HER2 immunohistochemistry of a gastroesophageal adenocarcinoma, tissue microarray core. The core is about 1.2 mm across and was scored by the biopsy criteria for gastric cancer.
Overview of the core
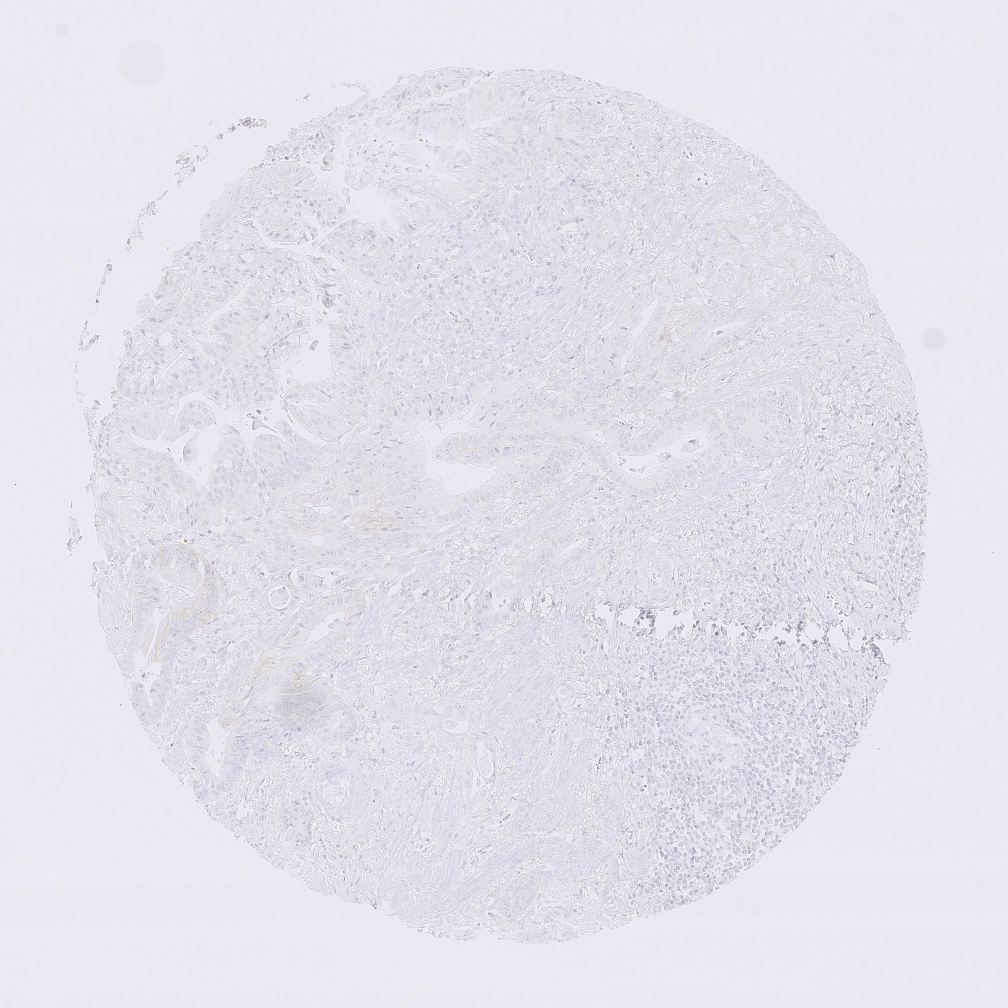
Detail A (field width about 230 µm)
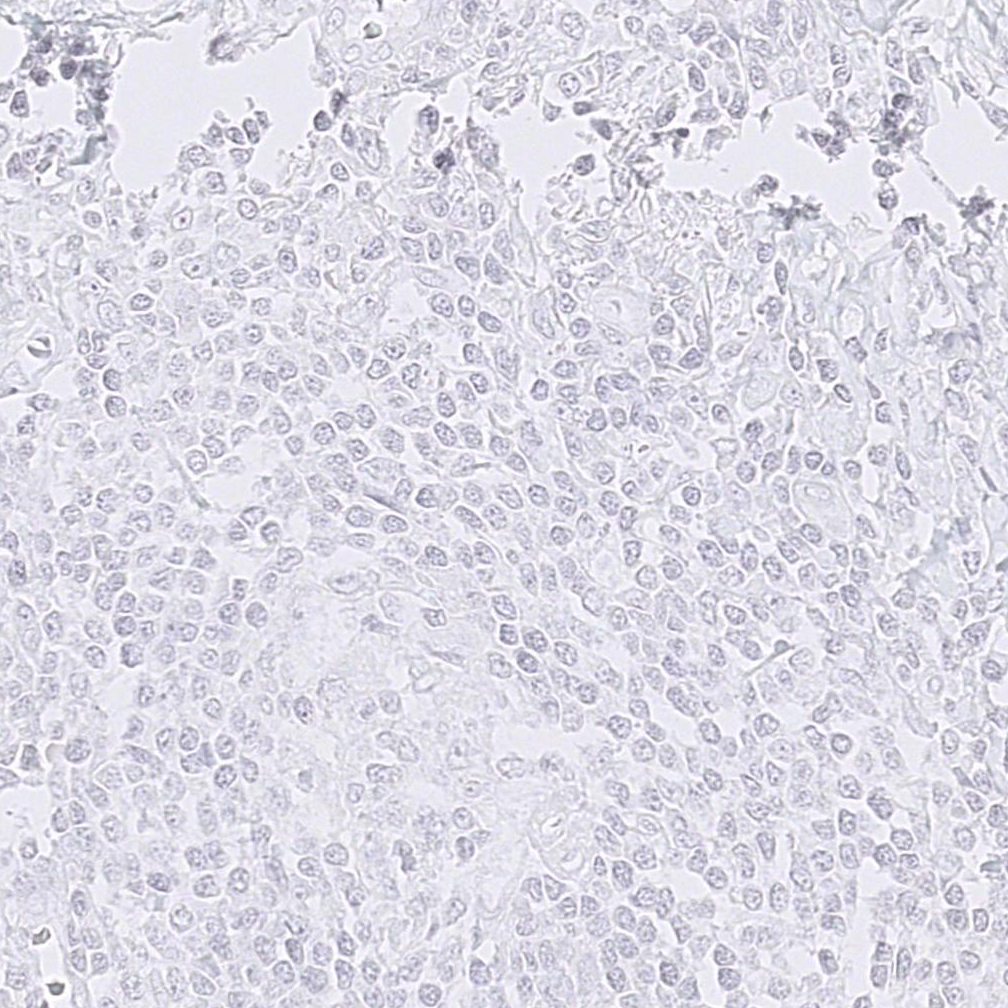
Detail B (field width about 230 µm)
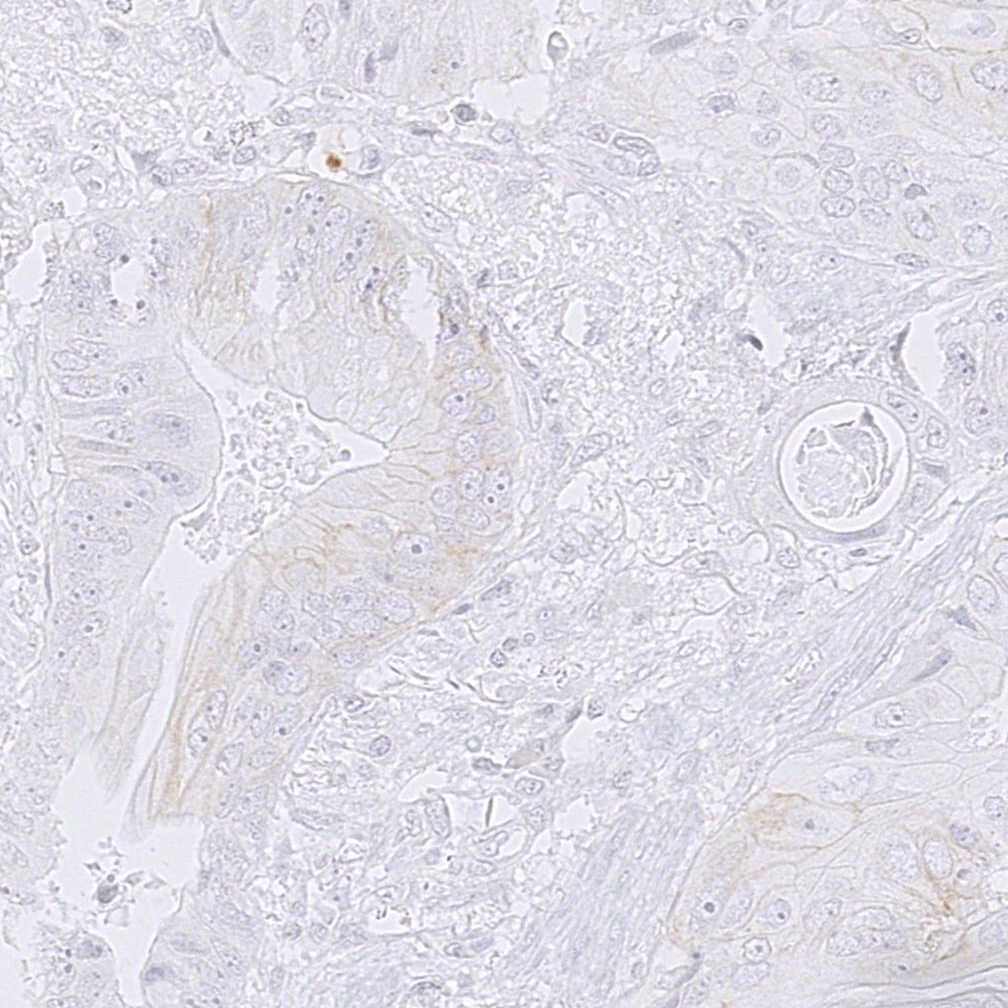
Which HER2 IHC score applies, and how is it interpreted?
Score 0, which is negative.